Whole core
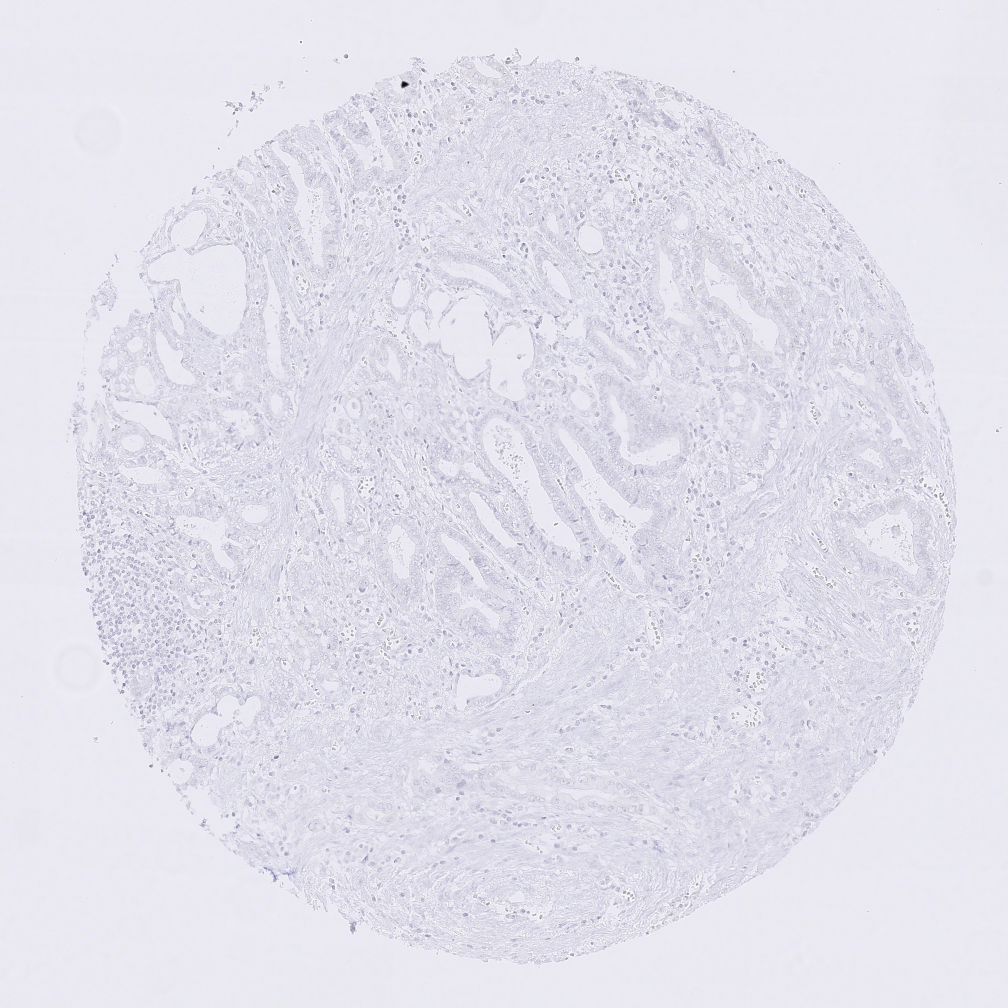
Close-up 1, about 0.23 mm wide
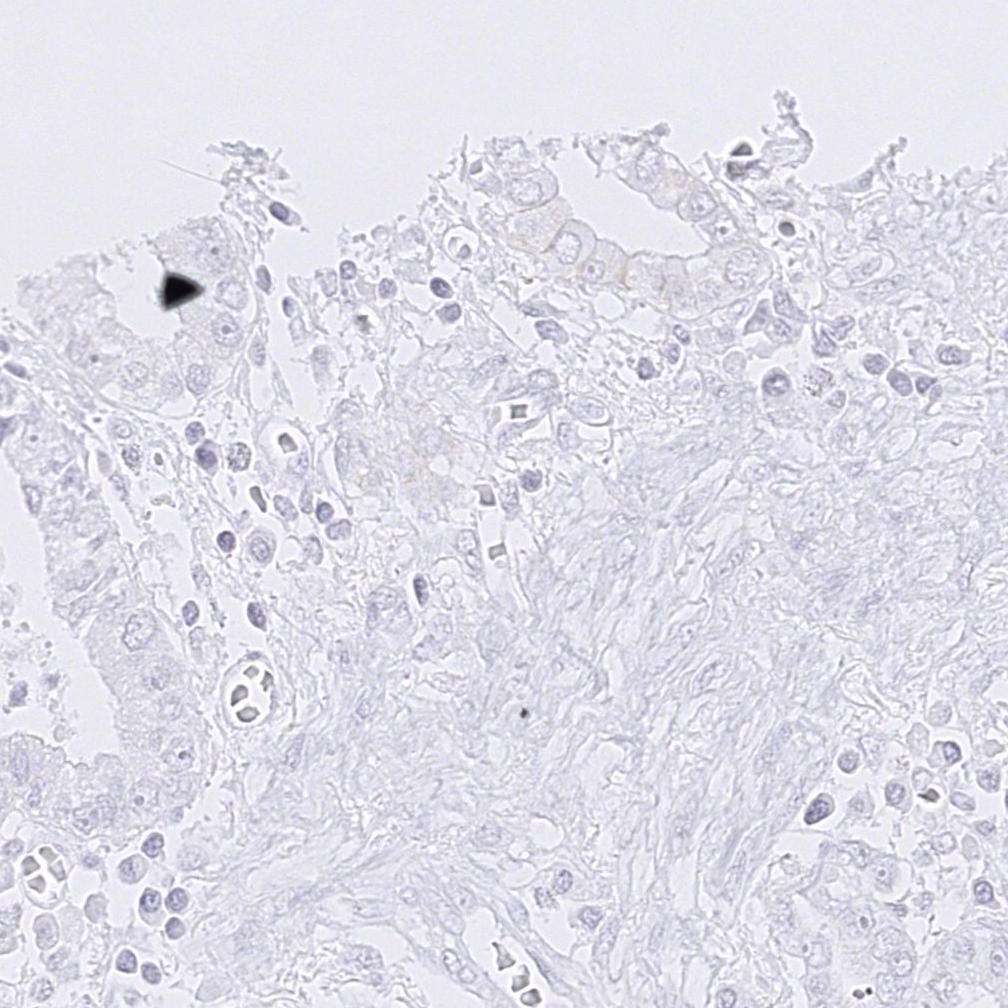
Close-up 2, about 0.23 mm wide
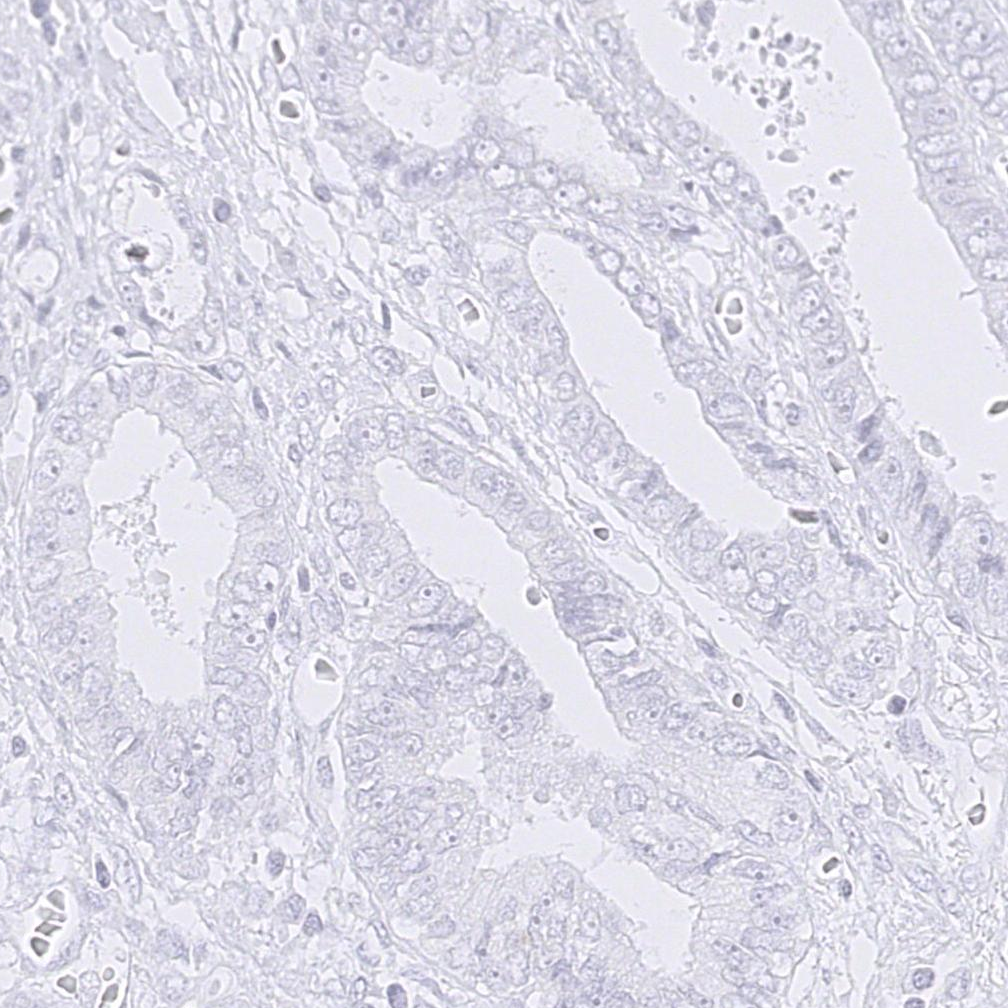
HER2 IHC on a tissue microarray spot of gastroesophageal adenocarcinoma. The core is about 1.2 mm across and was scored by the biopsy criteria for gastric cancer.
HER2 IHC score: 0 (negative).